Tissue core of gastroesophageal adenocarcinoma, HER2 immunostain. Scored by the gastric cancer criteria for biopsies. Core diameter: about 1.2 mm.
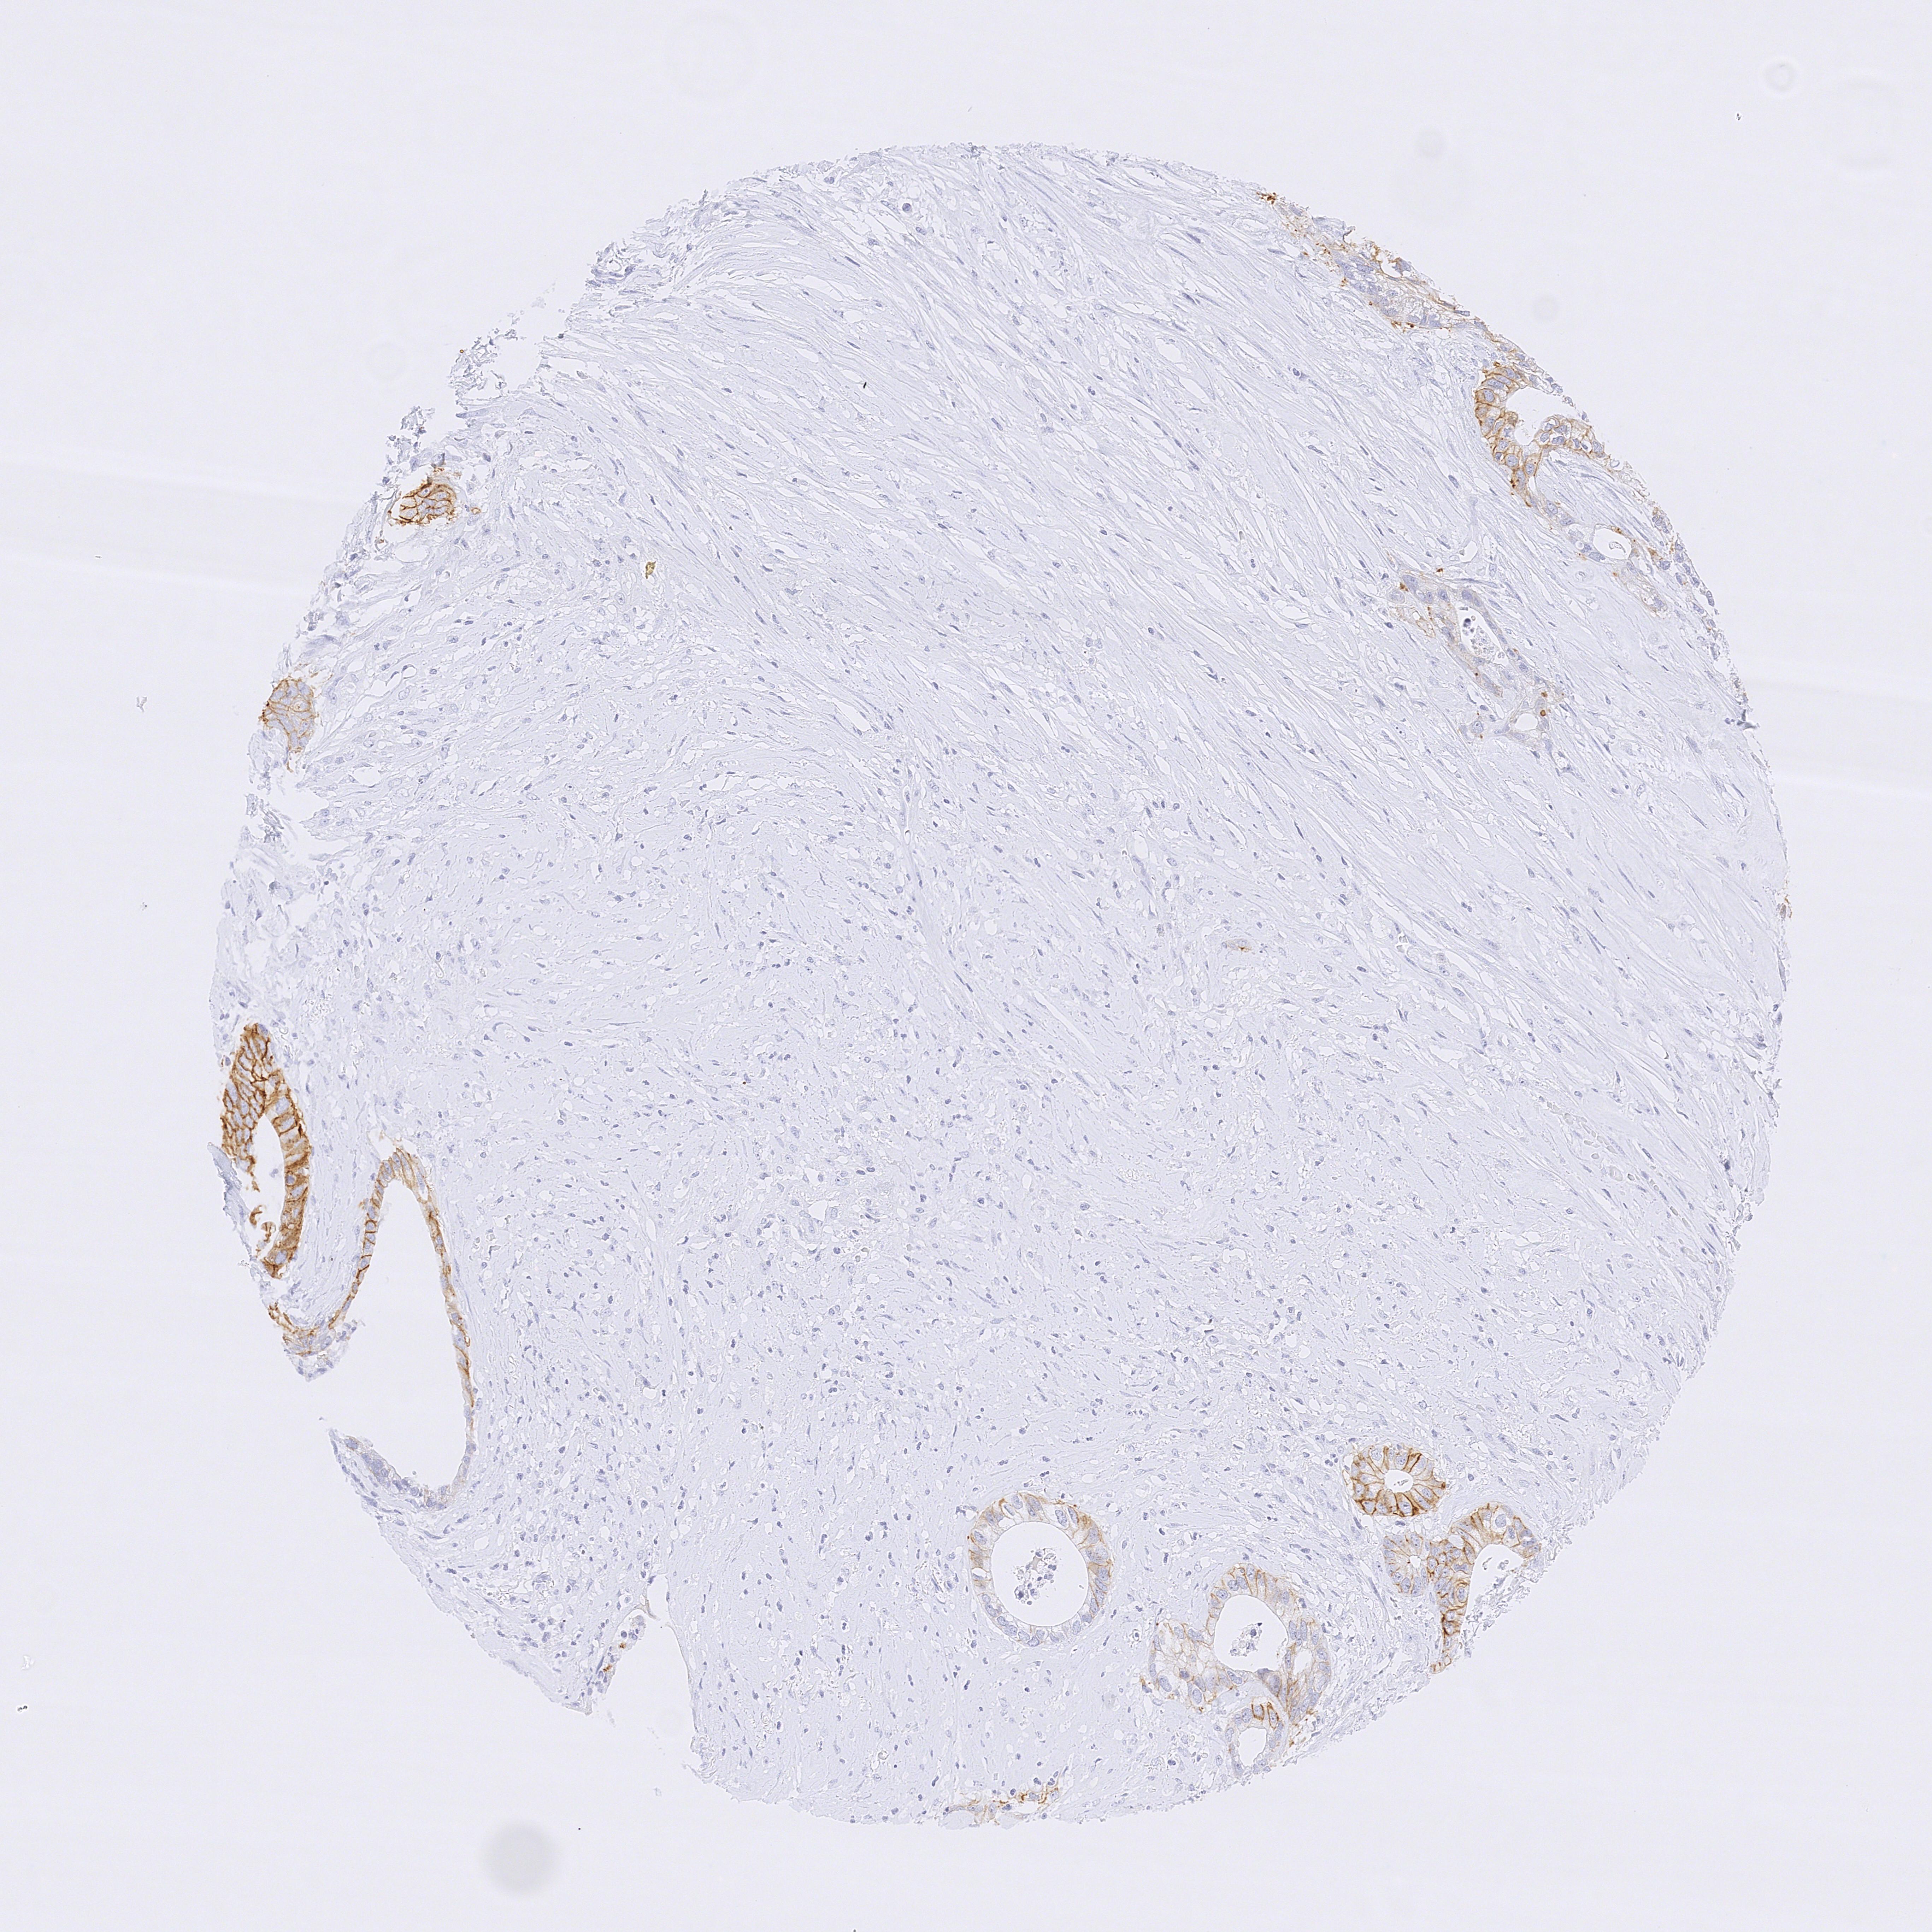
IHC score: 3+
Interpretation: positive